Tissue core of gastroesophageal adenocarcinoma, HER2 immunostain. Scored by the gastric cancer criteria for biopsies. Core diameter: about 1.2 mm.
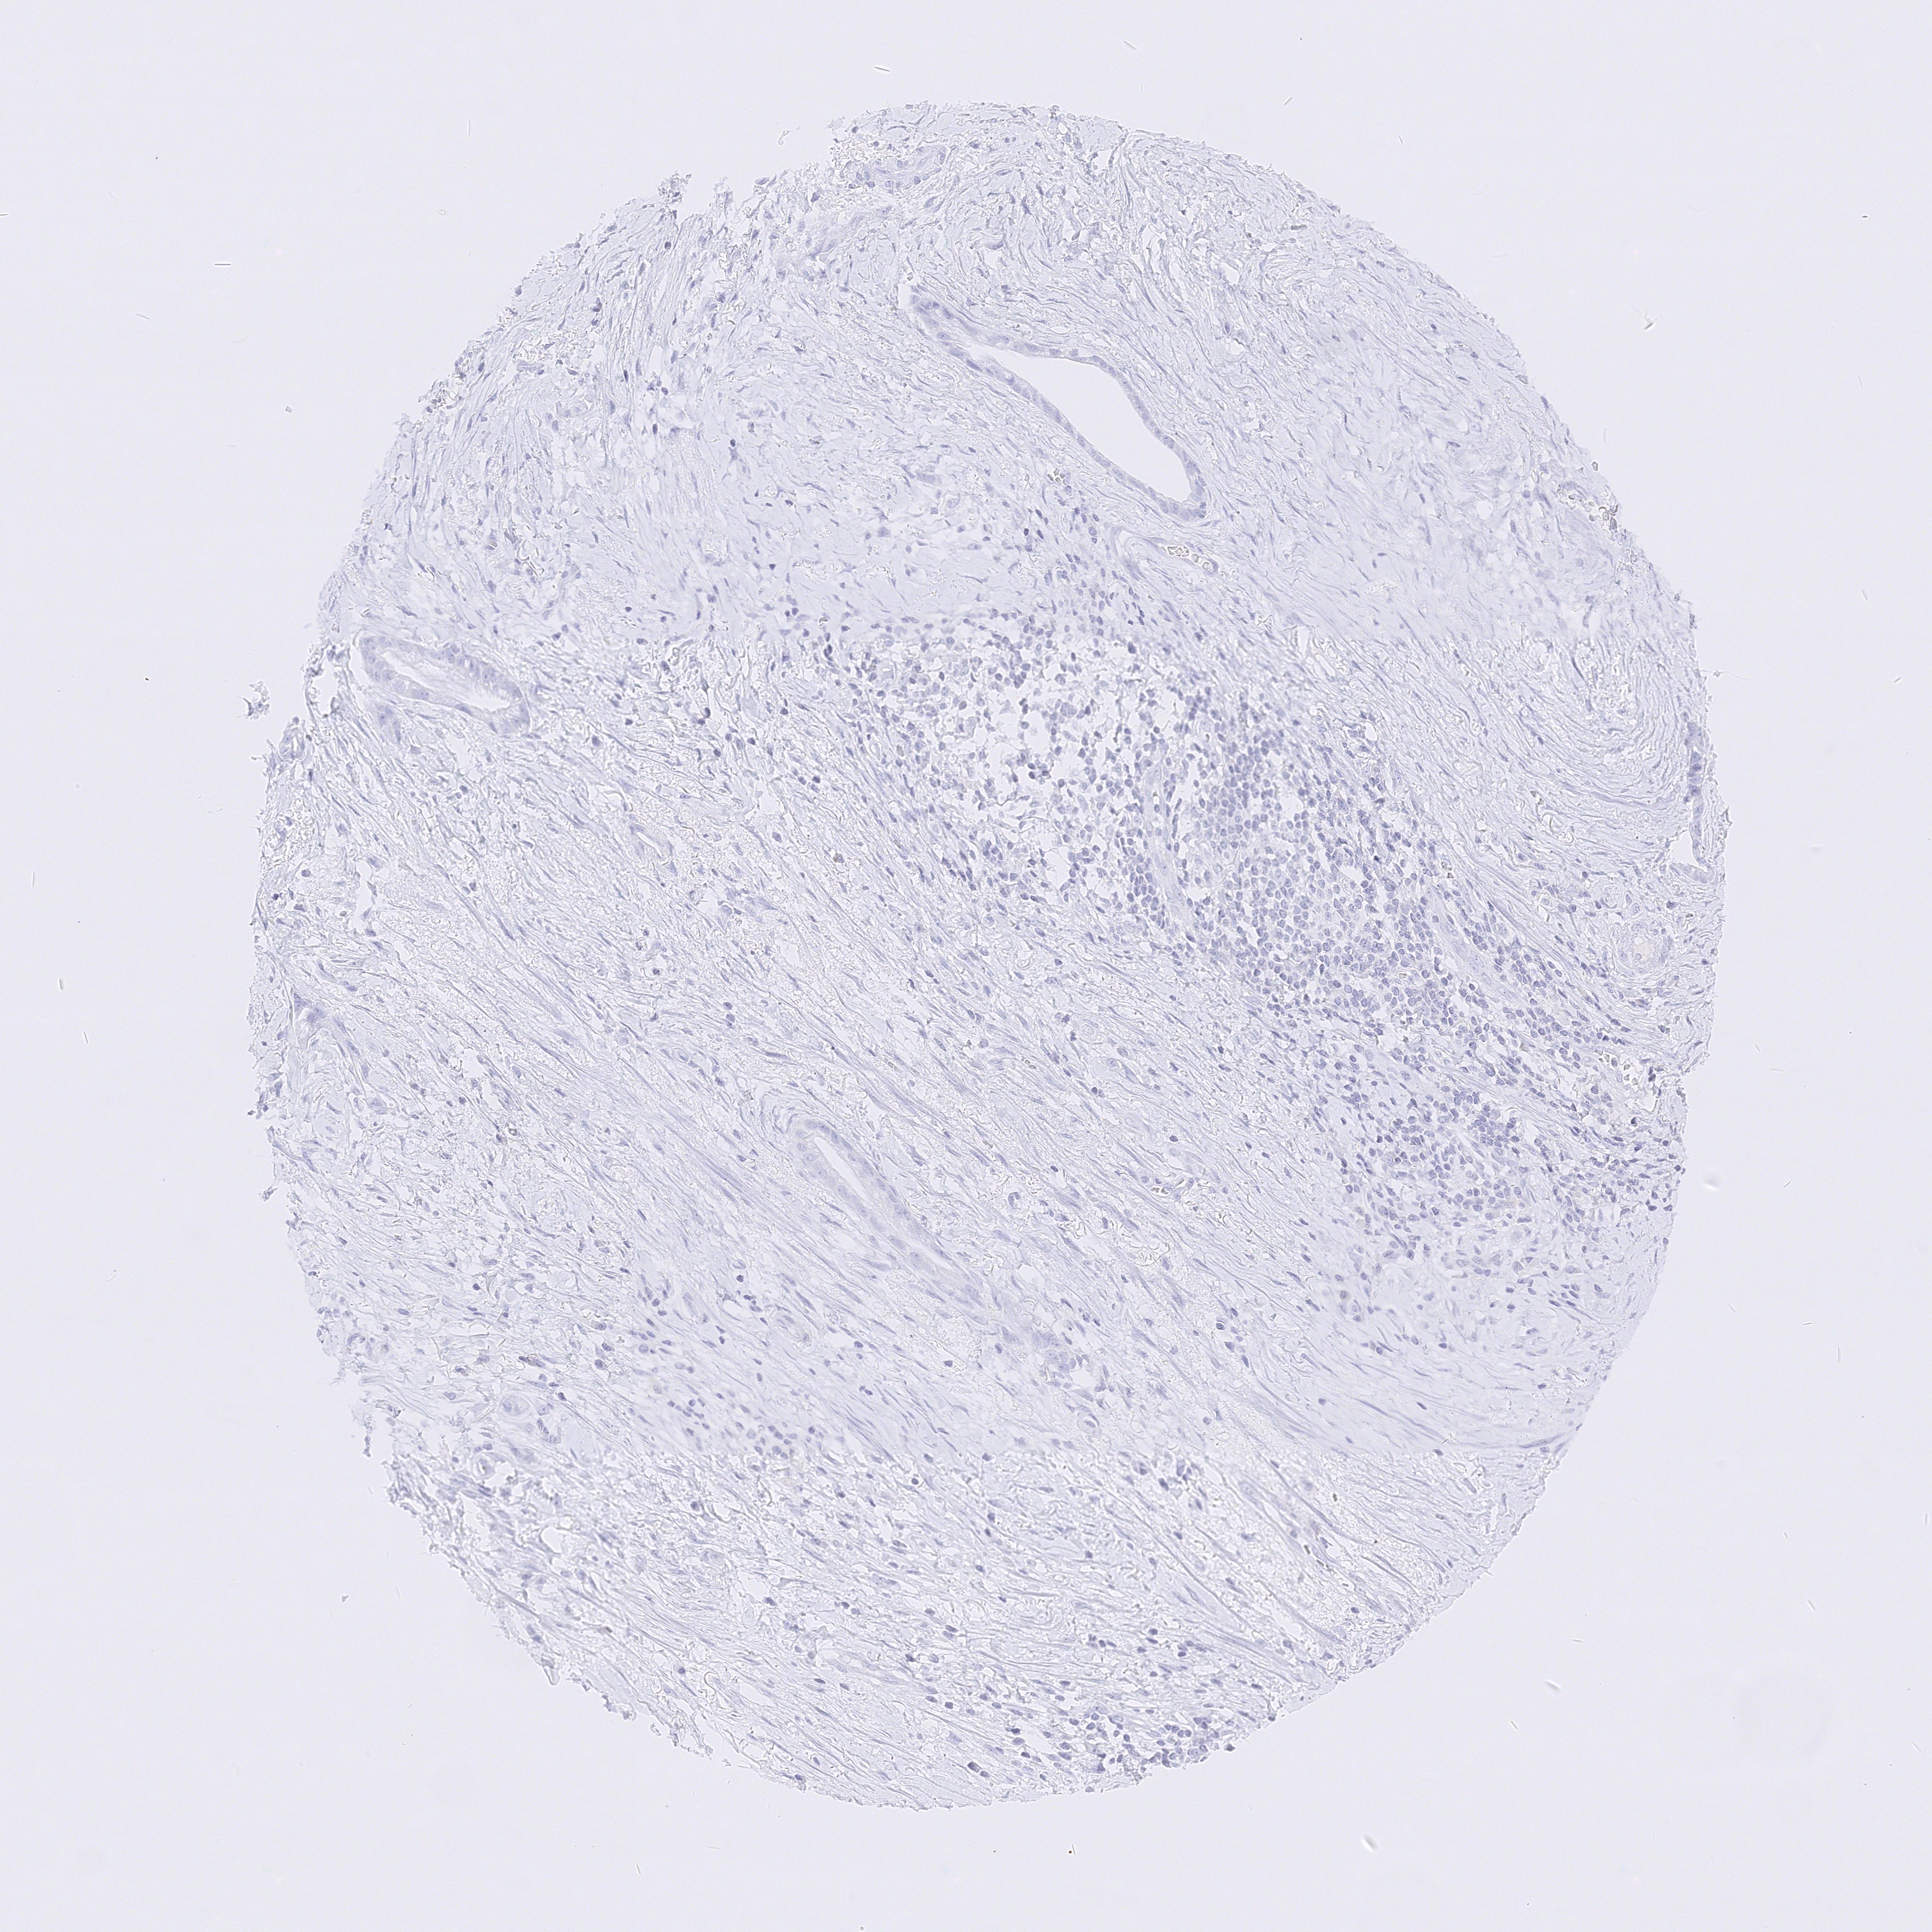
IHC score: 0
Interpretation: negative